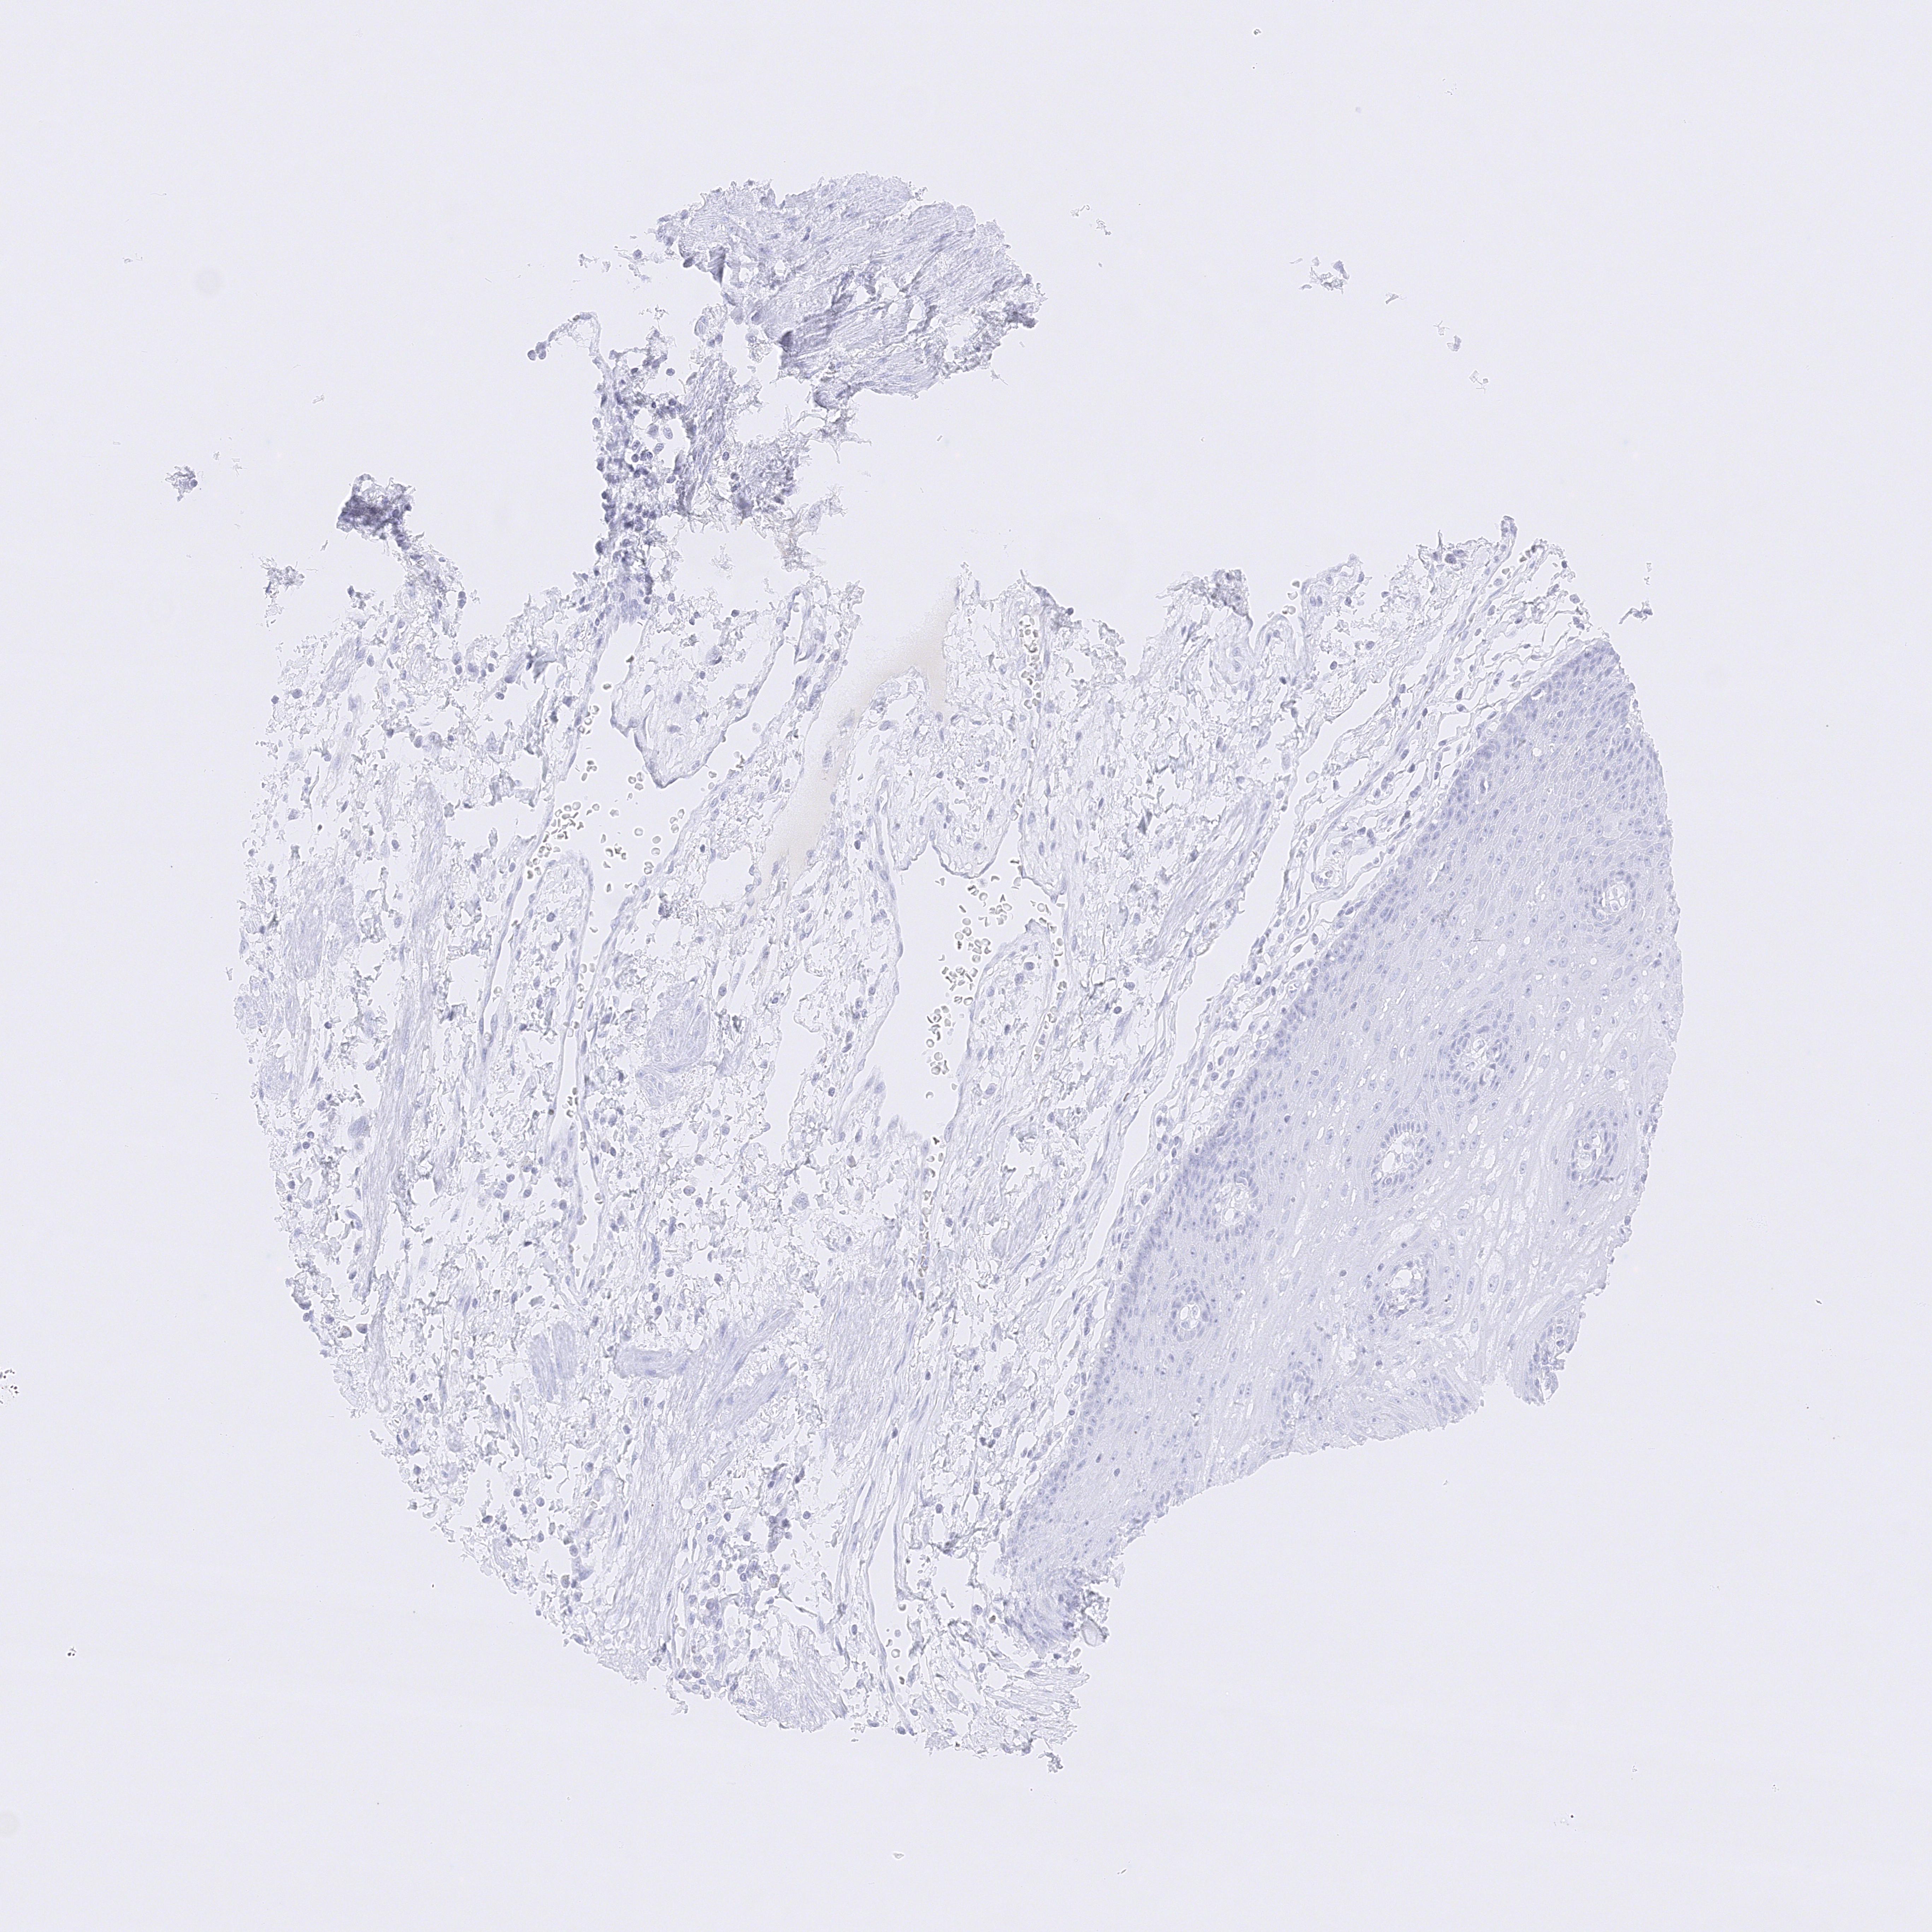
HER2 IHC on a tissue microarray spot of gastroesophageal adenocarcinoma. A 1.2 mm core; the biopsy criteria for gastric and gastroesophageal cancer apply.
{"her2_ihc_score": "0", "interpretation": "negative"}